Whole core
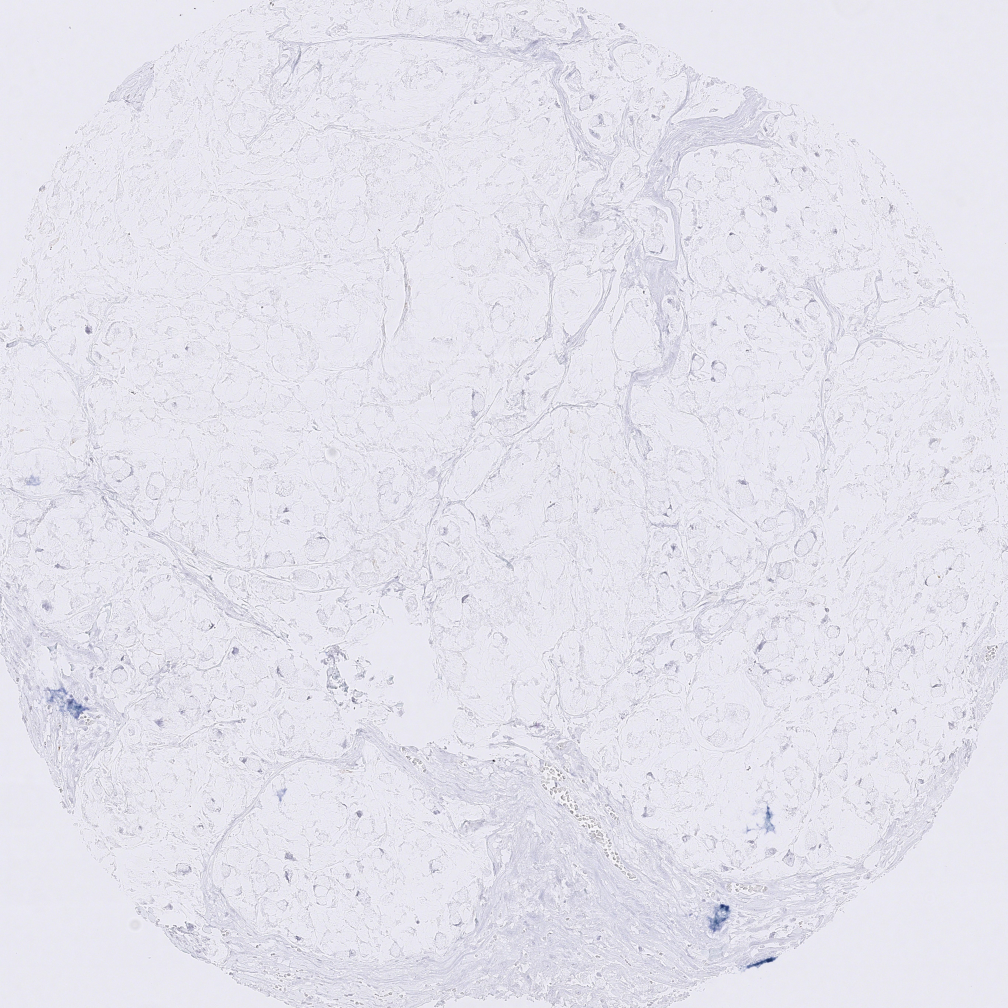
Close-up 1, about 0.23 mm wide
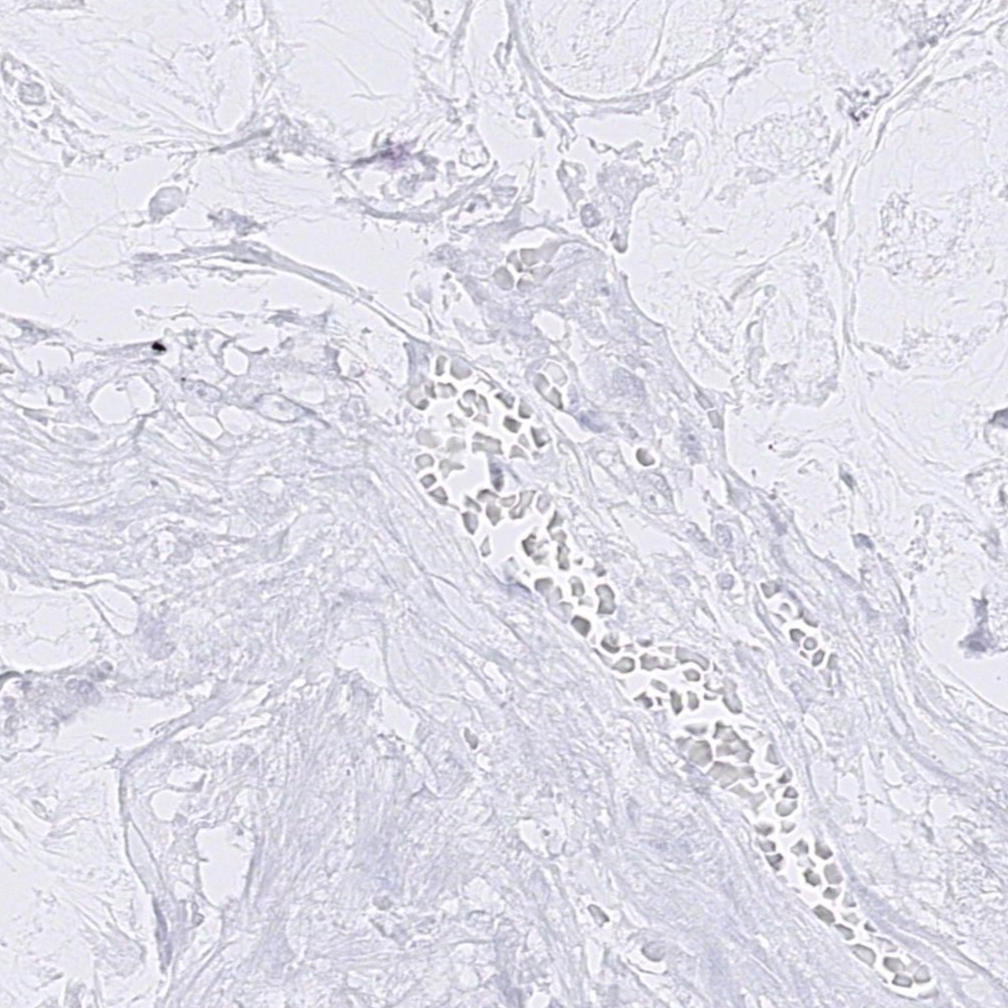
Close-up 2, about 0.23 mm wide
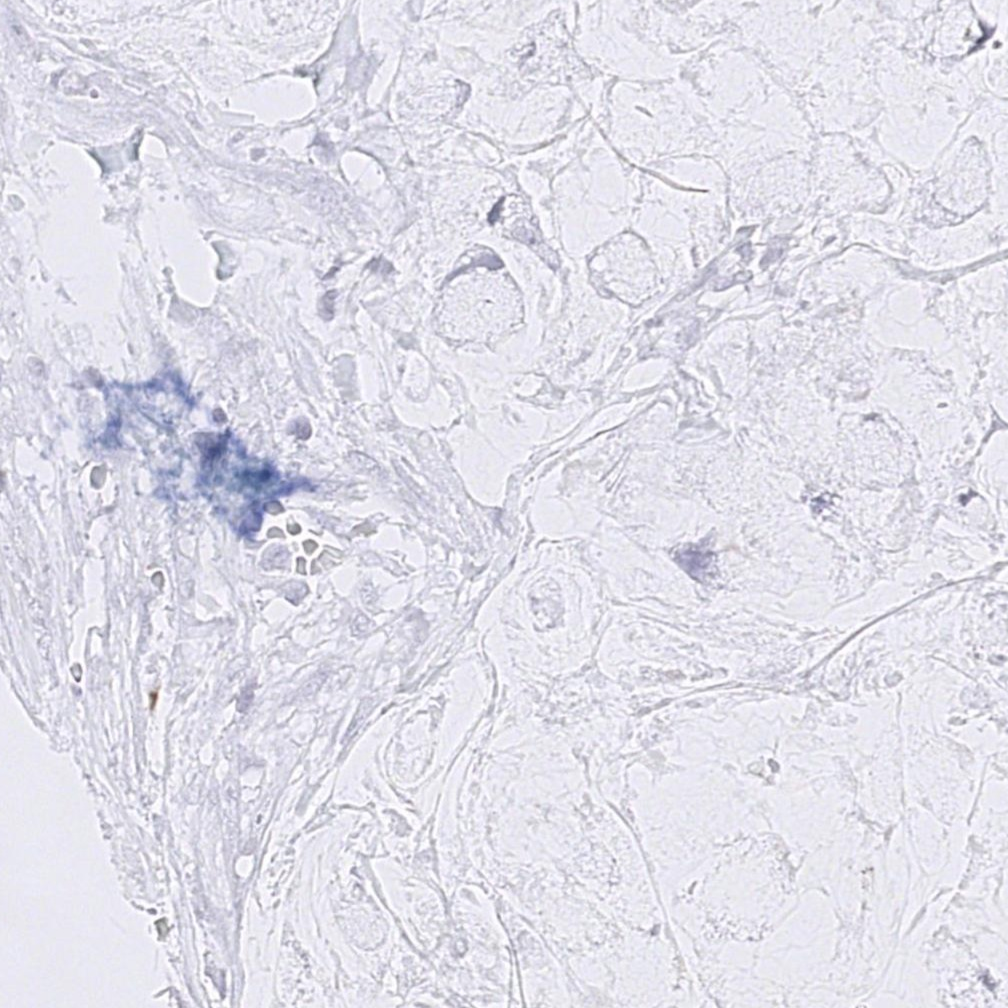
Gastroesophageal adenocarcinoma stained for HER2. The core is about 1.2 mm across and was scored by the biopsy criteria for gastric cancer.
{"her2_score": "0", "interpretation": "negative"}